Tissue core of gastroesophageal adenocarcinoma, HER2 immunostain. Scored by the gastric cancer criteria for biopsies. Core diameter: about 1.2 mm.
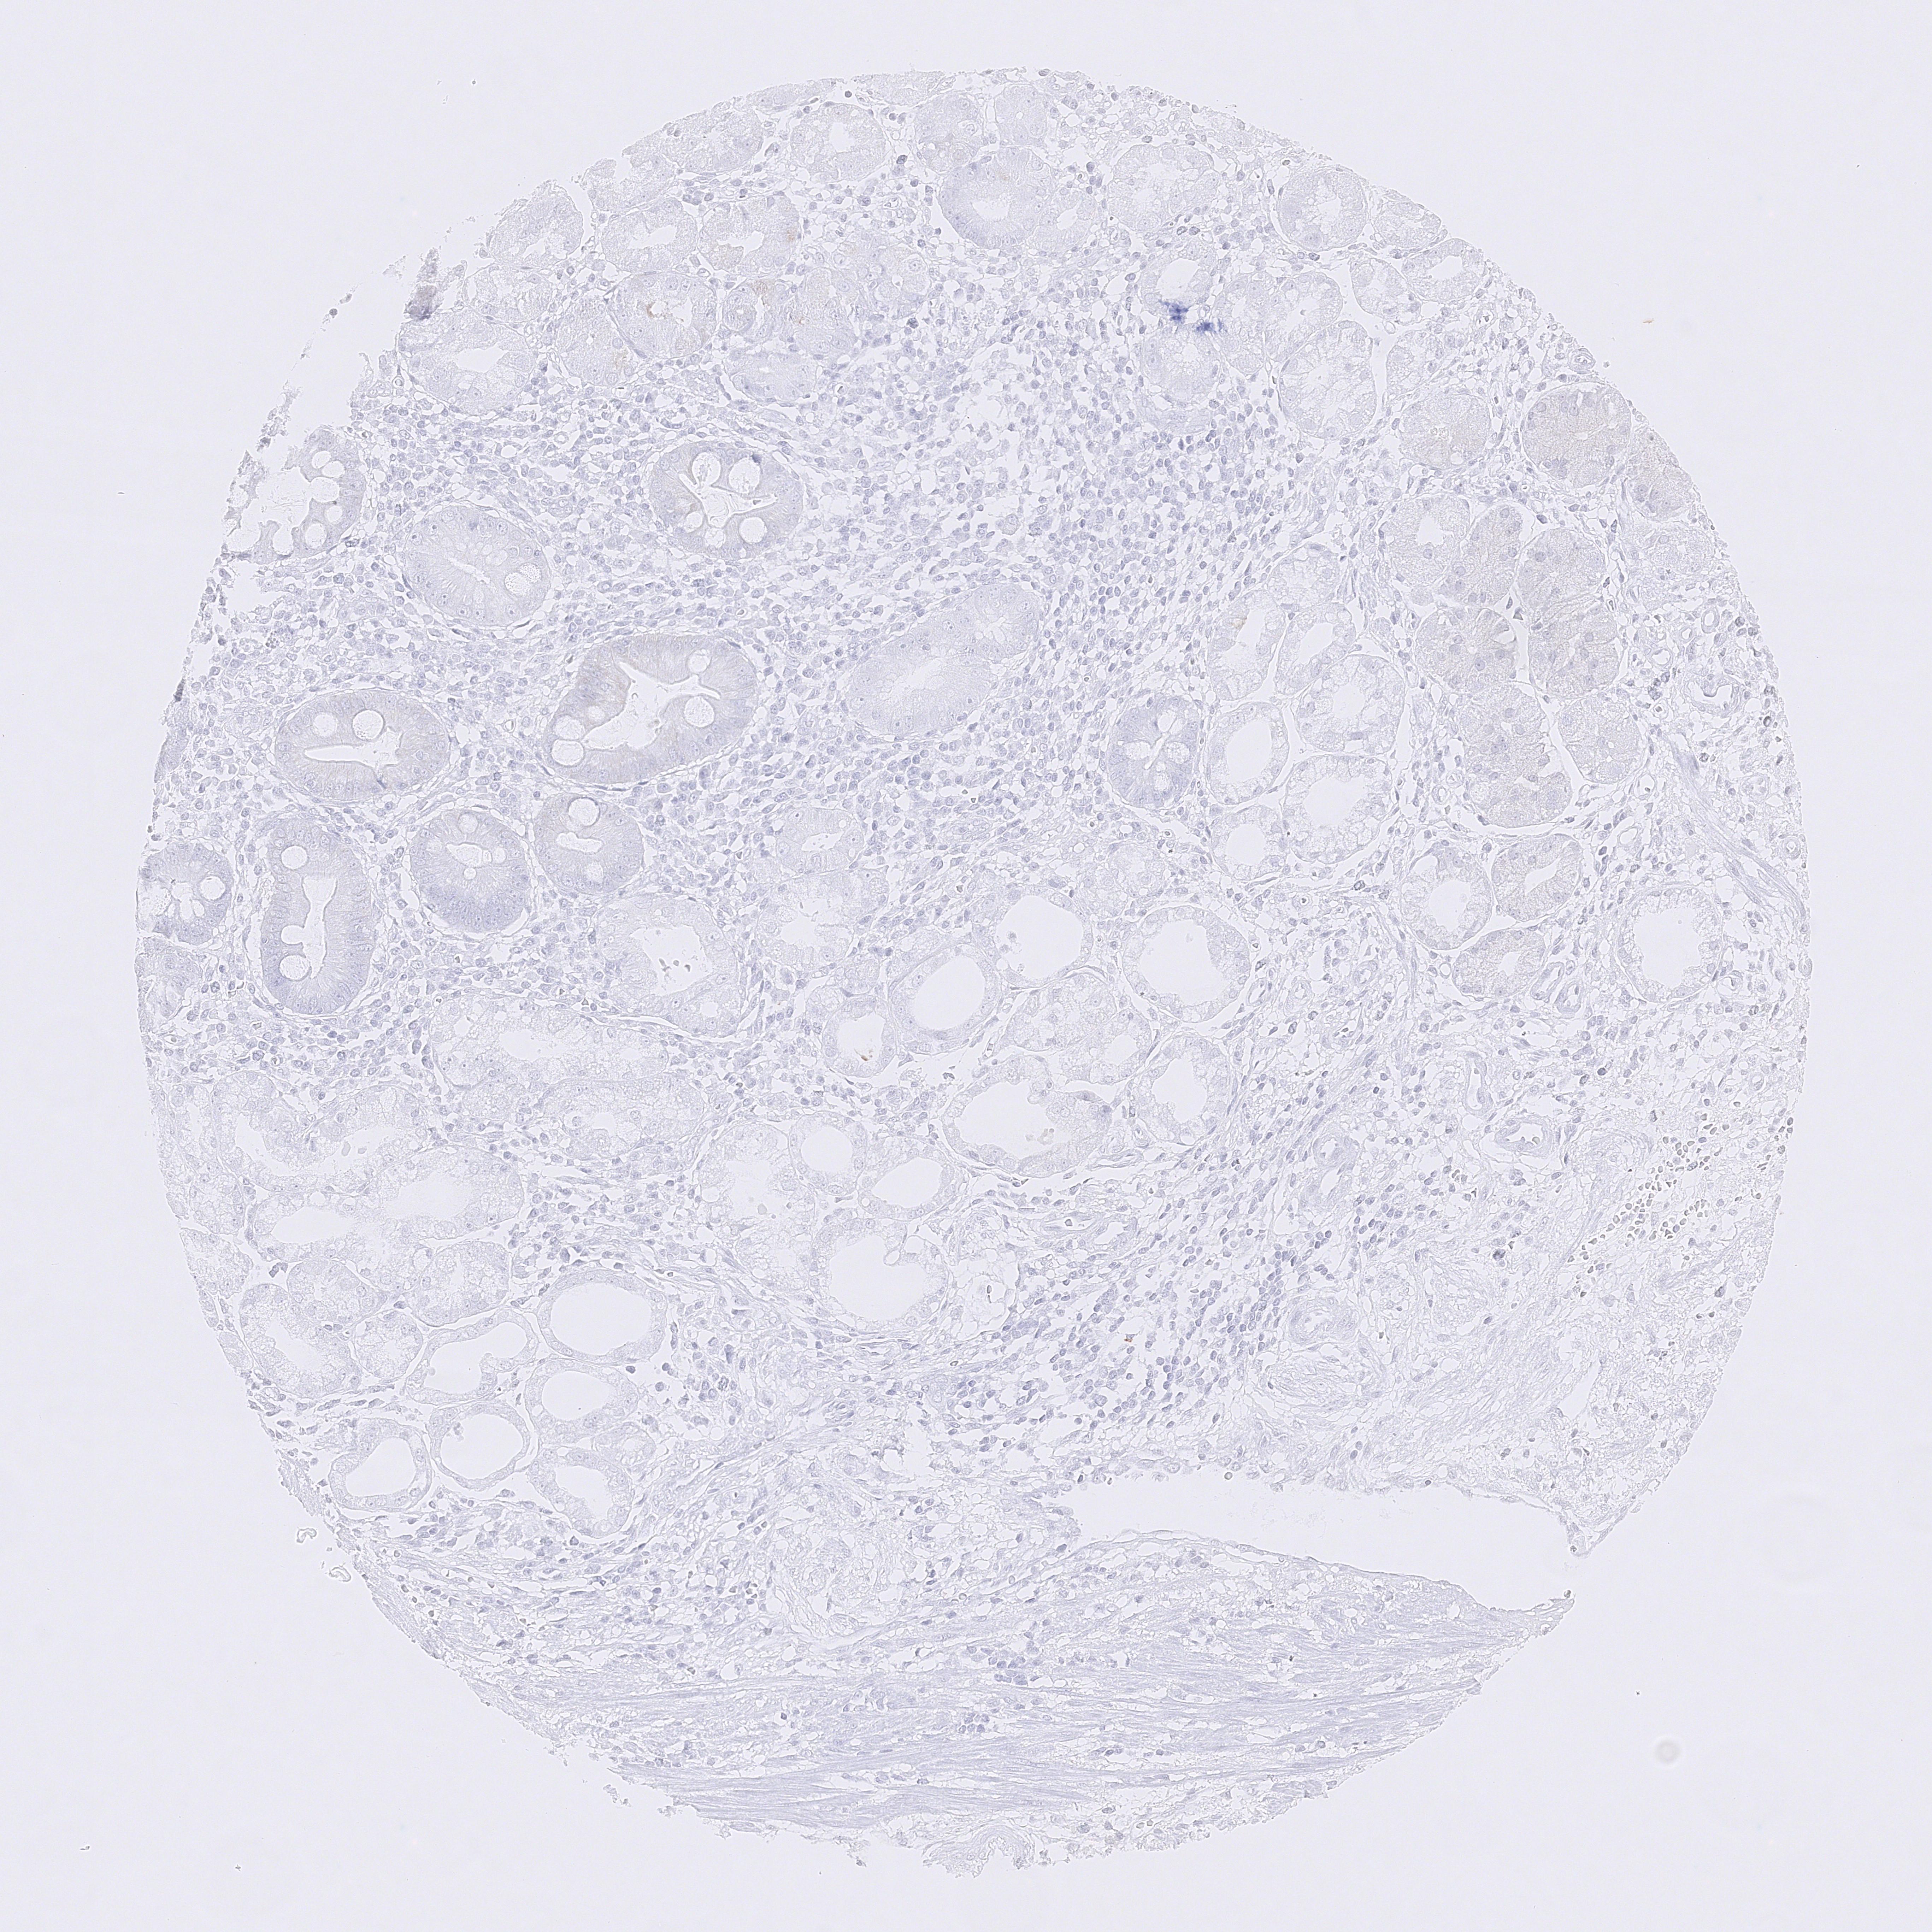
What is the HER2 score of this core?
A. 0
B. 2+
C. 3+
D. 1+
A. 0